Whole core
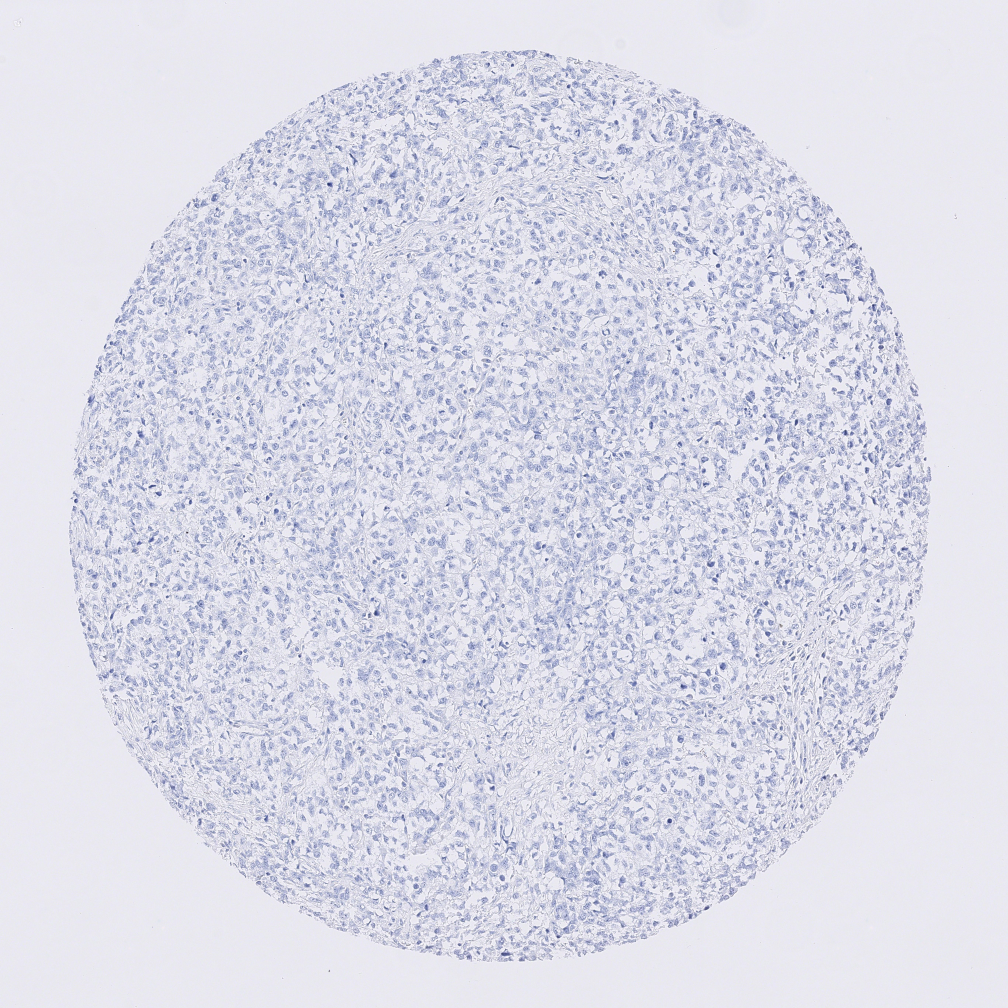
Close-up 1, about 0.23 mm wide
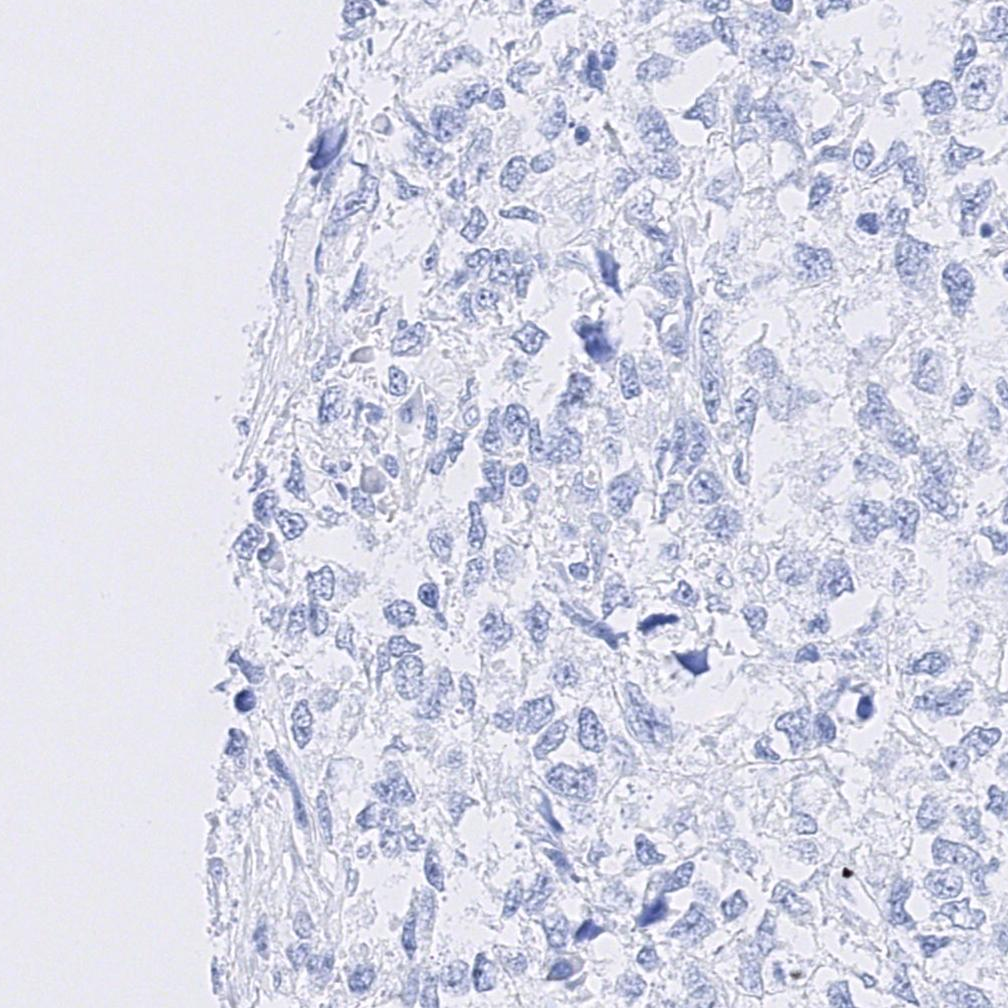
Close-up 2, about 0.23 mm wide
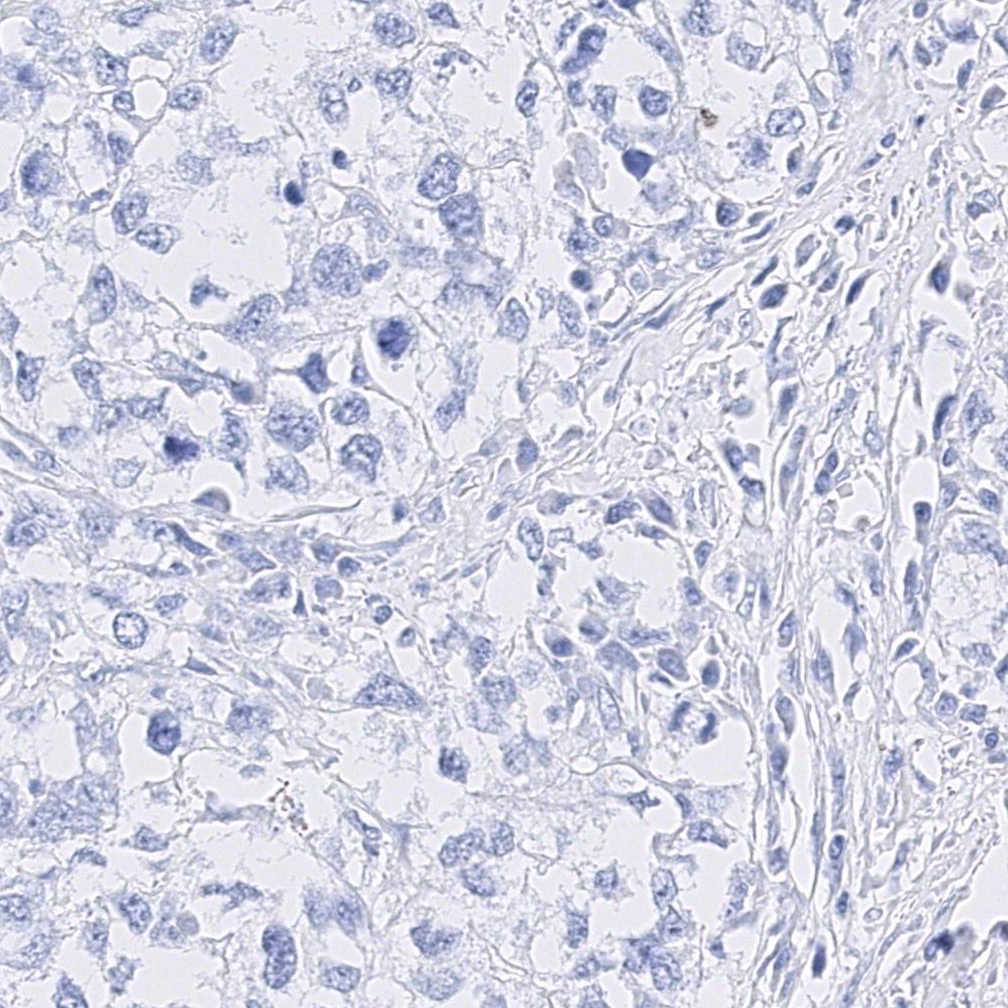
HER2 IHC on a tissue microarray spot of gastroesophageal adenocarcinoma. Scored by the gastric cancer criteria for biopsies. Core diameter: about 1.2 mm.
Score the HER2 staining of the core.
IHC score 0, negative.